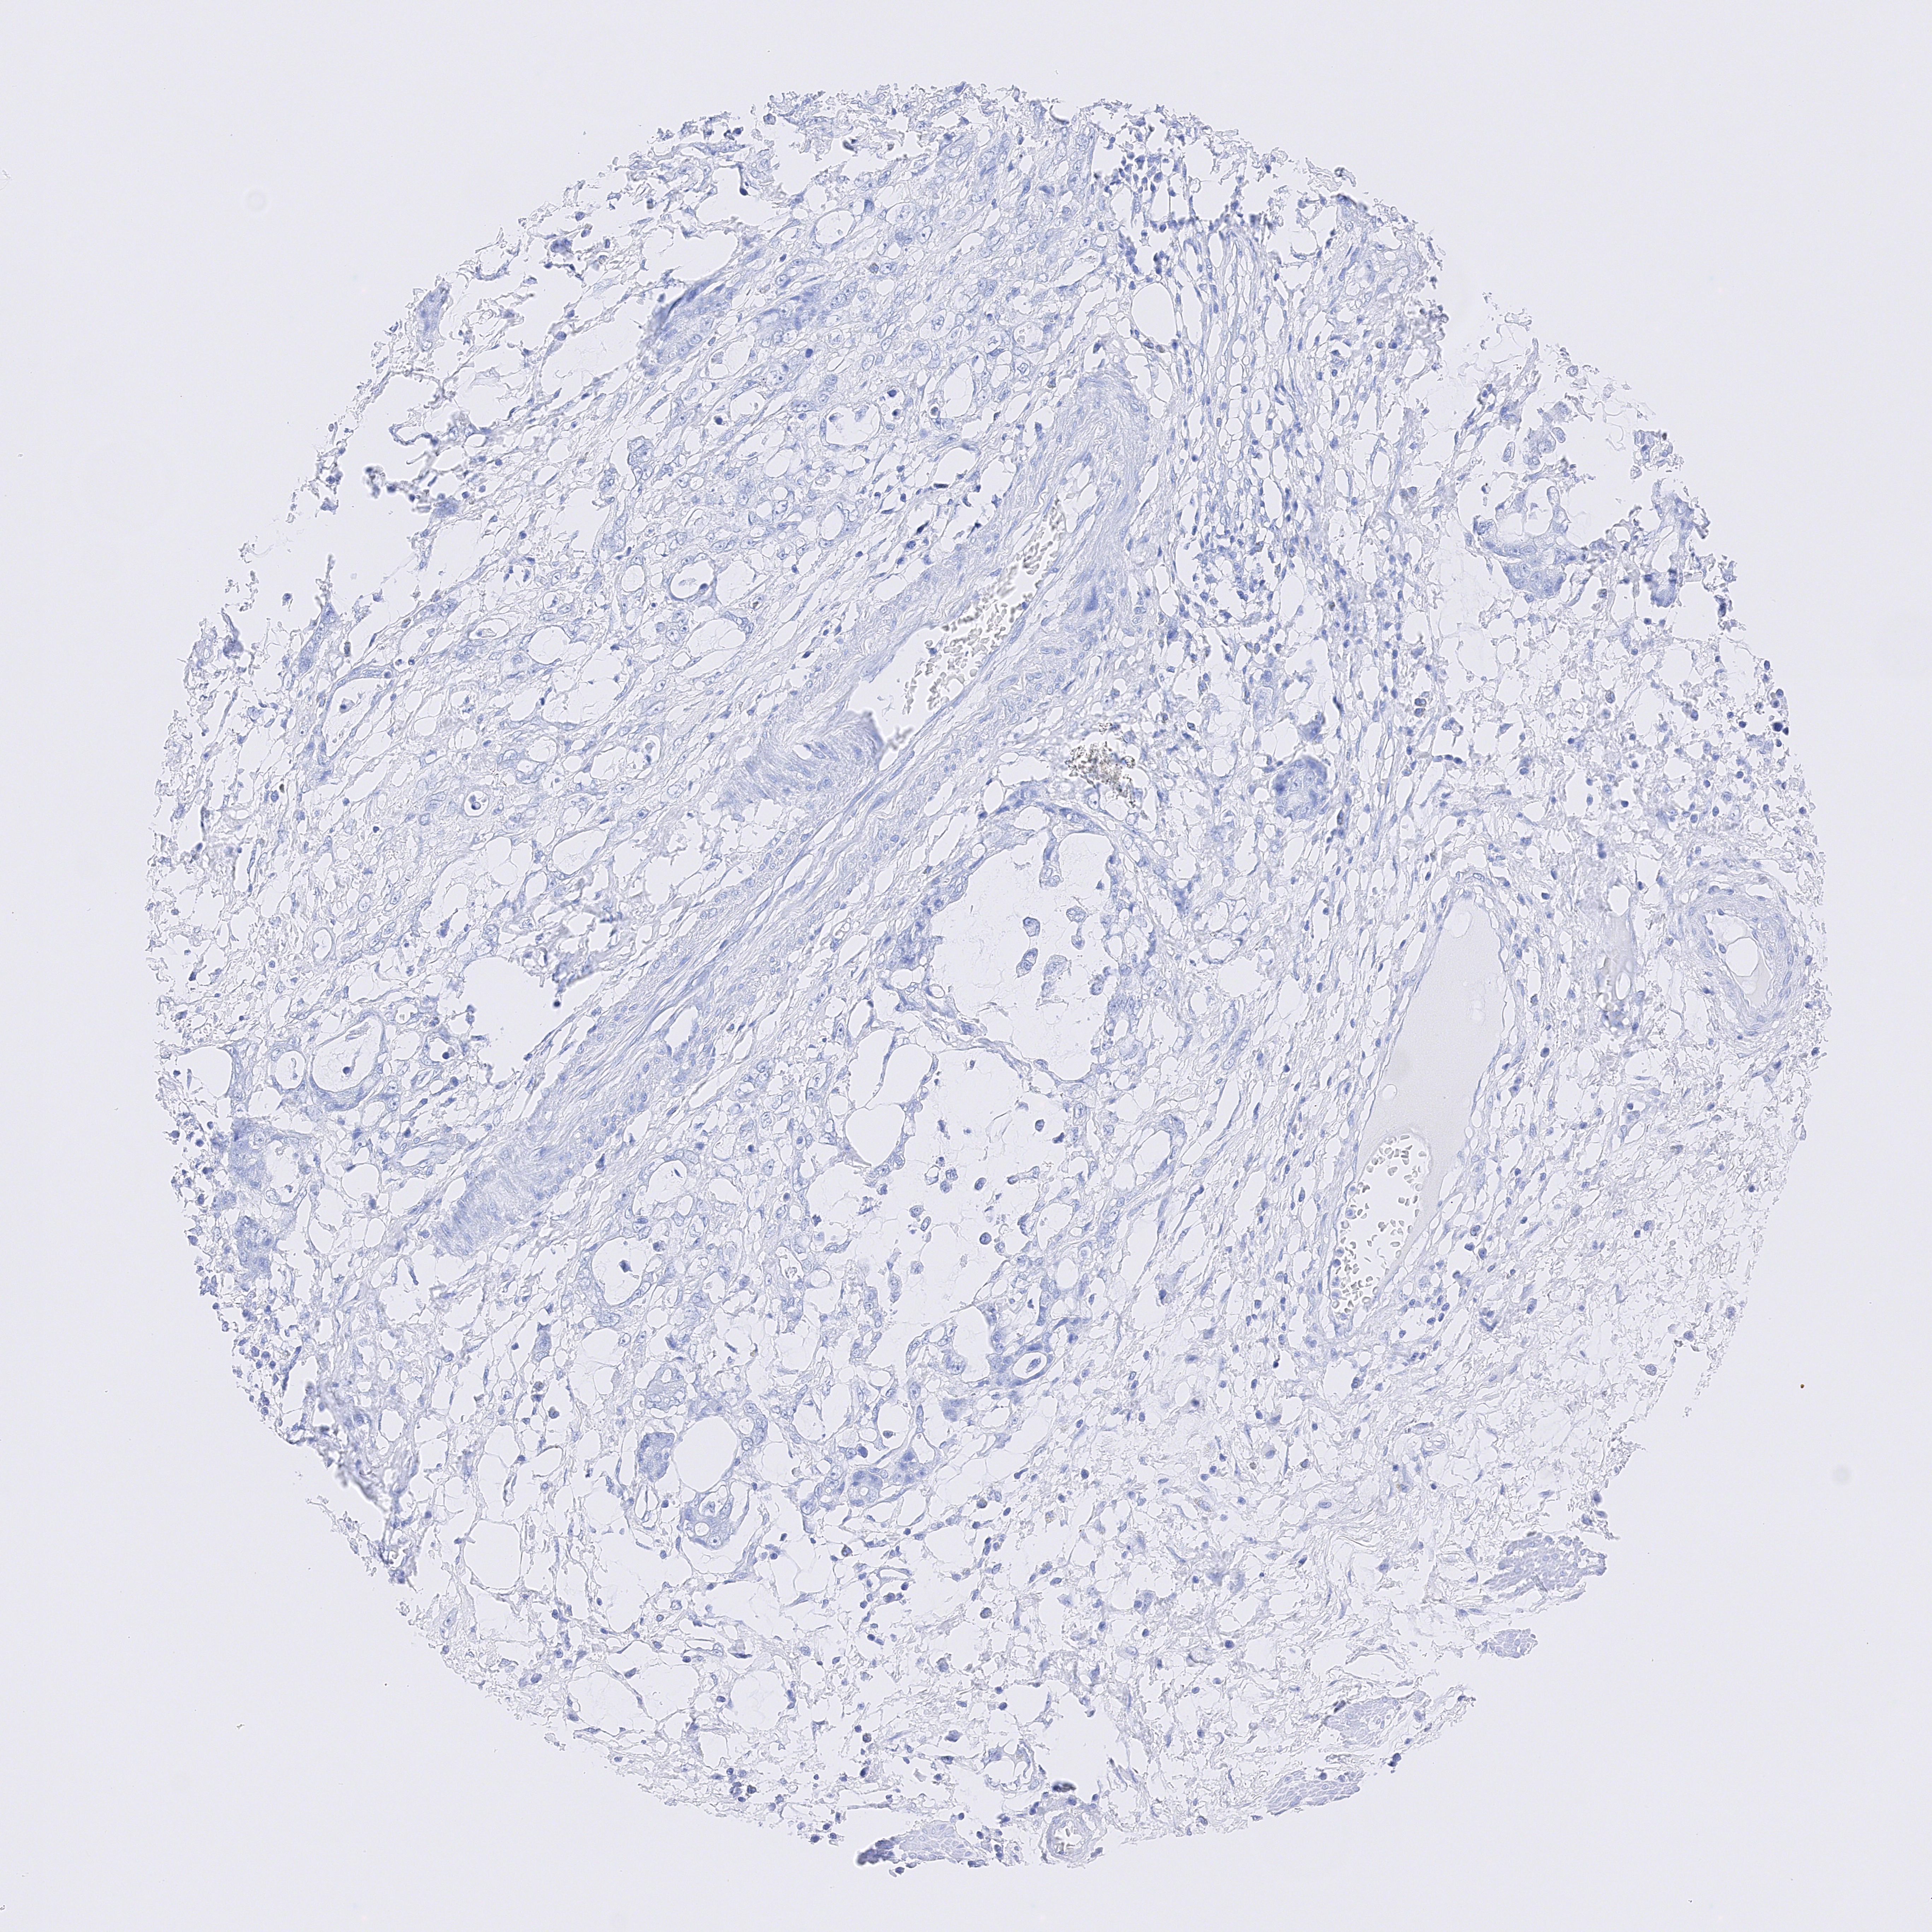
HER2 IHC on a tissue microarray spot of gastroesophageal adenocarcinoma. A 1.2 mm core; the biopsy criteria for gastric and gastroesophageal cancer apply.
IHC score 0, defined as no membrane staining, or staining in fewer than 5 tumor cells. The result is negative.